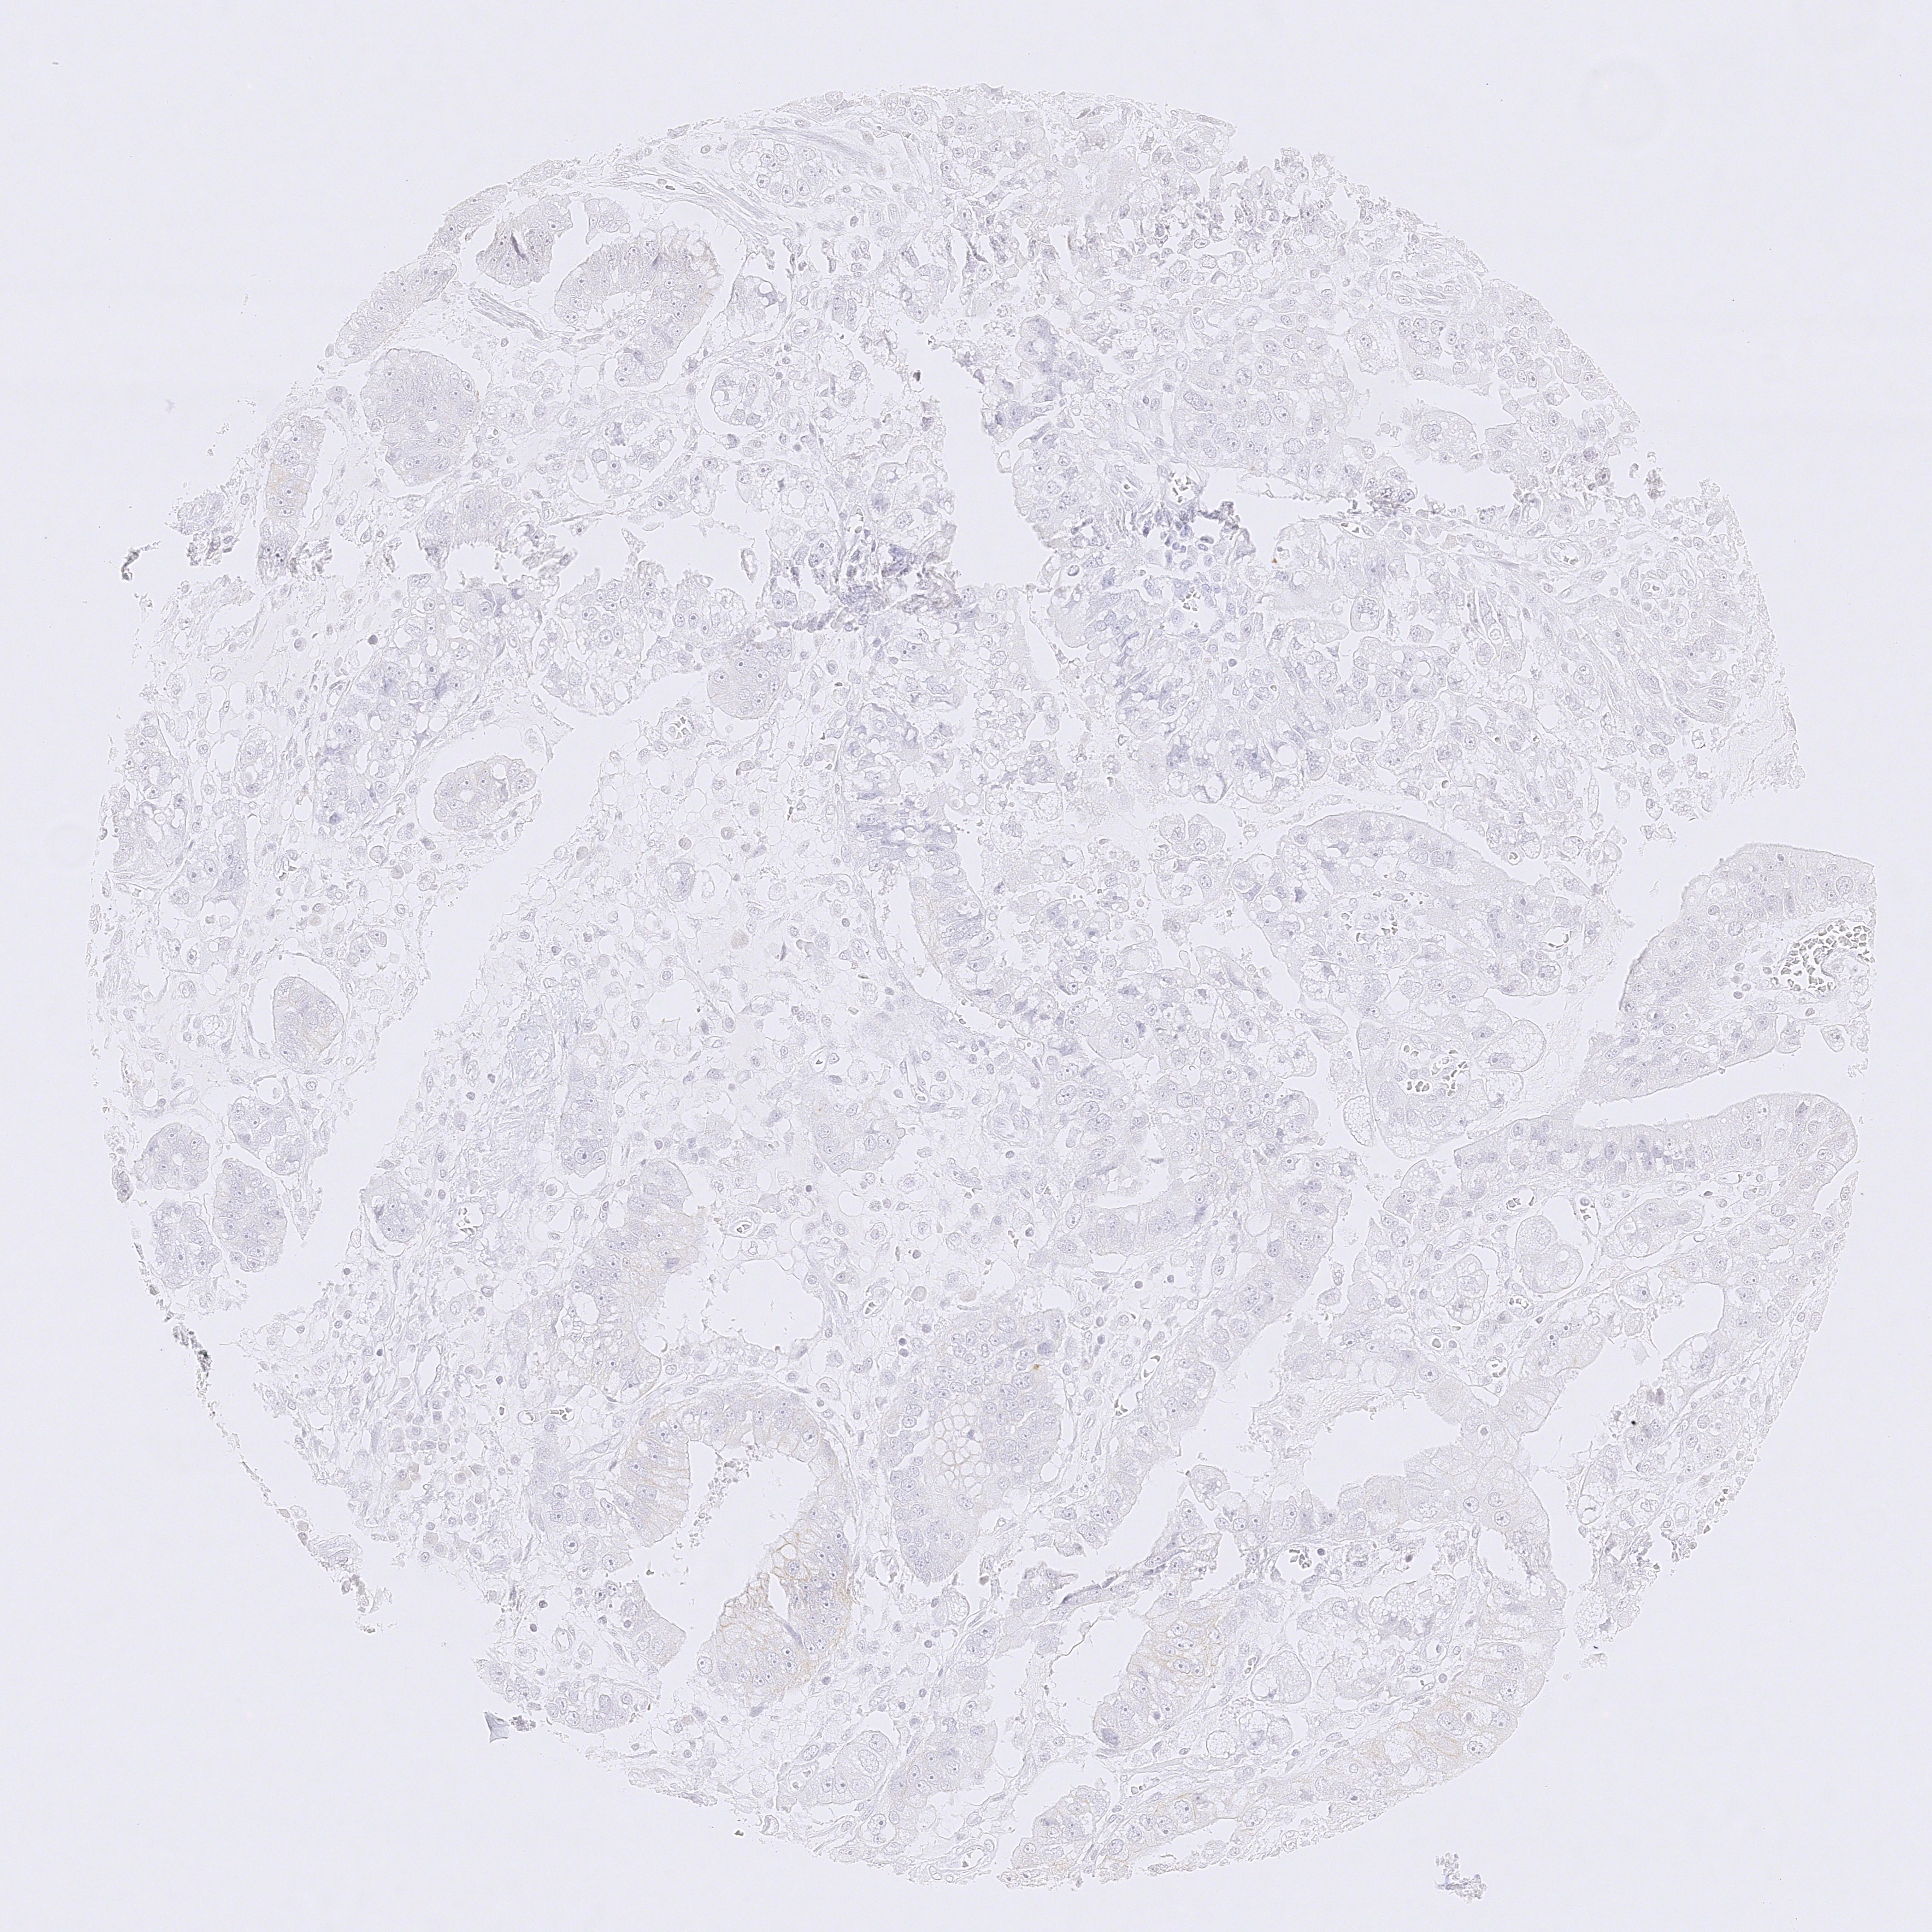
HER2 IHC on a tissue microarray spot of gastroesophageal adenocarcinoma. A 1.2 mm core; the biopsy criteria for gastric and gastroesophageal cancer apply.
HER2 IHC score: 0
Interpretation: negative